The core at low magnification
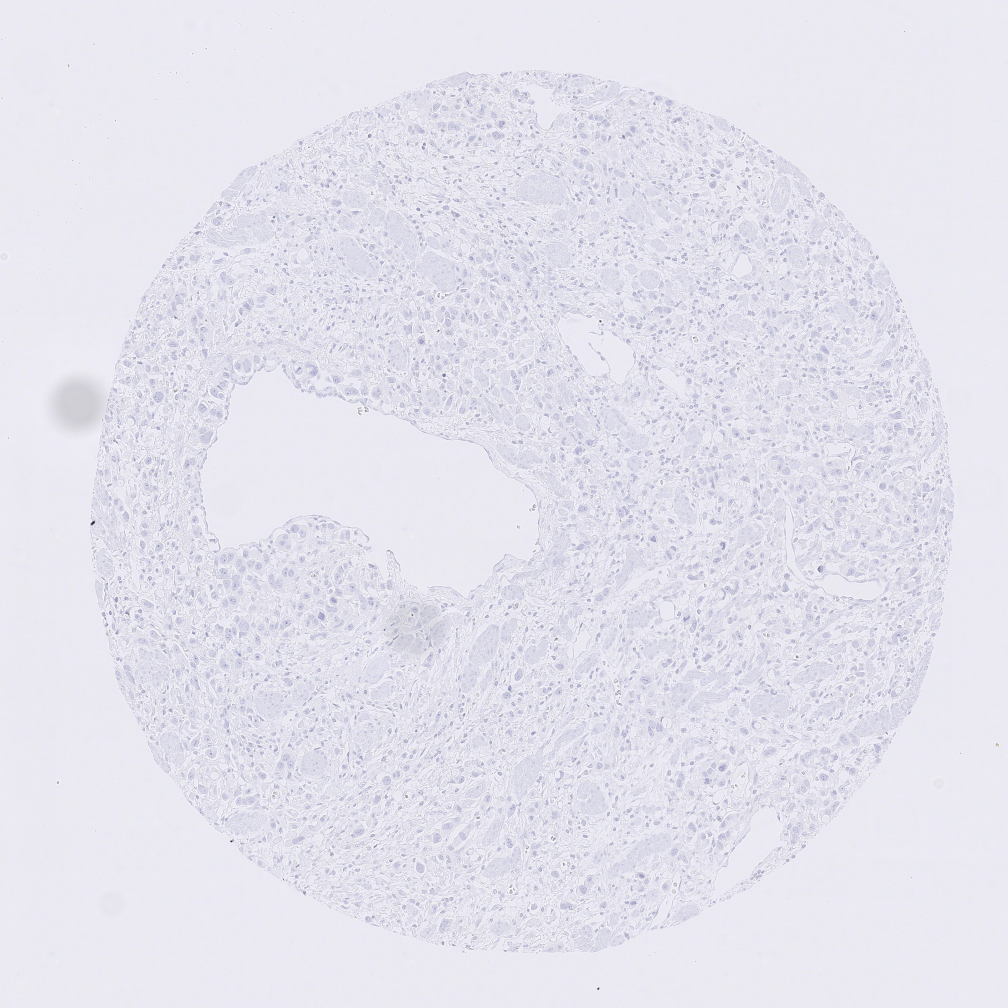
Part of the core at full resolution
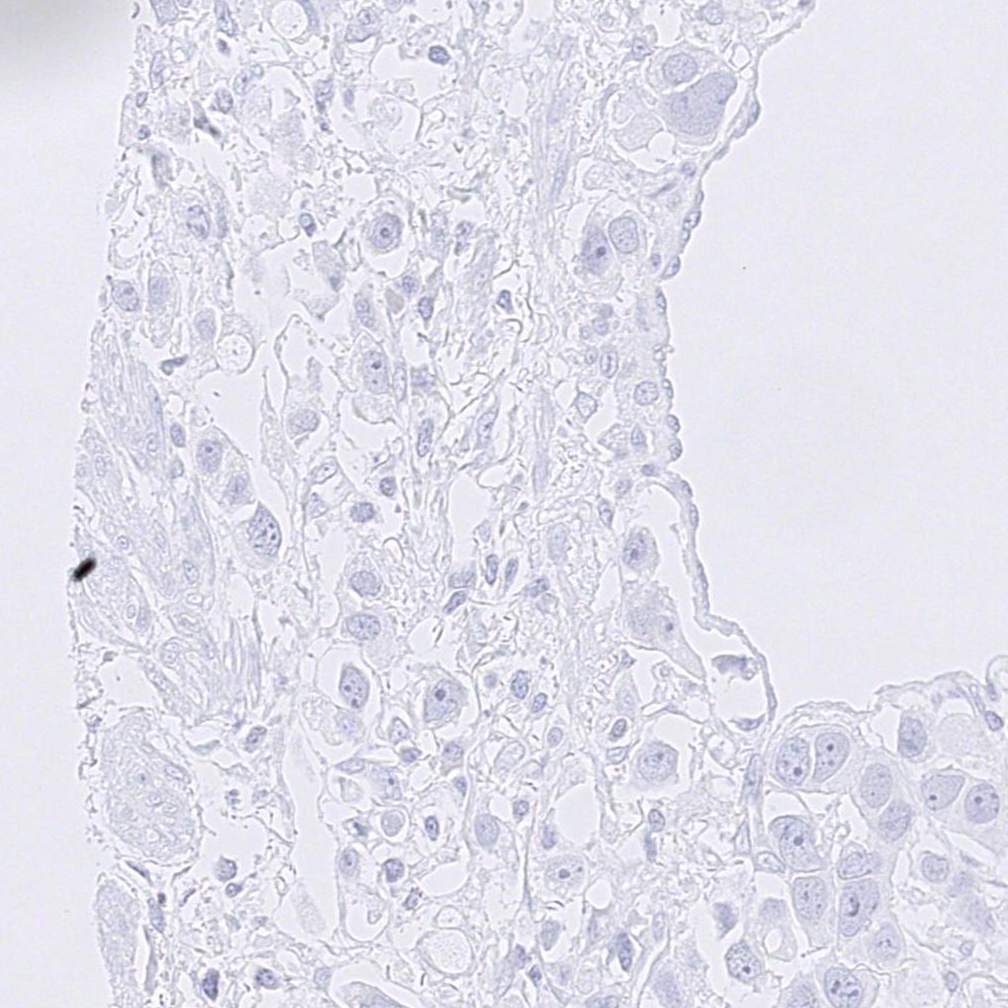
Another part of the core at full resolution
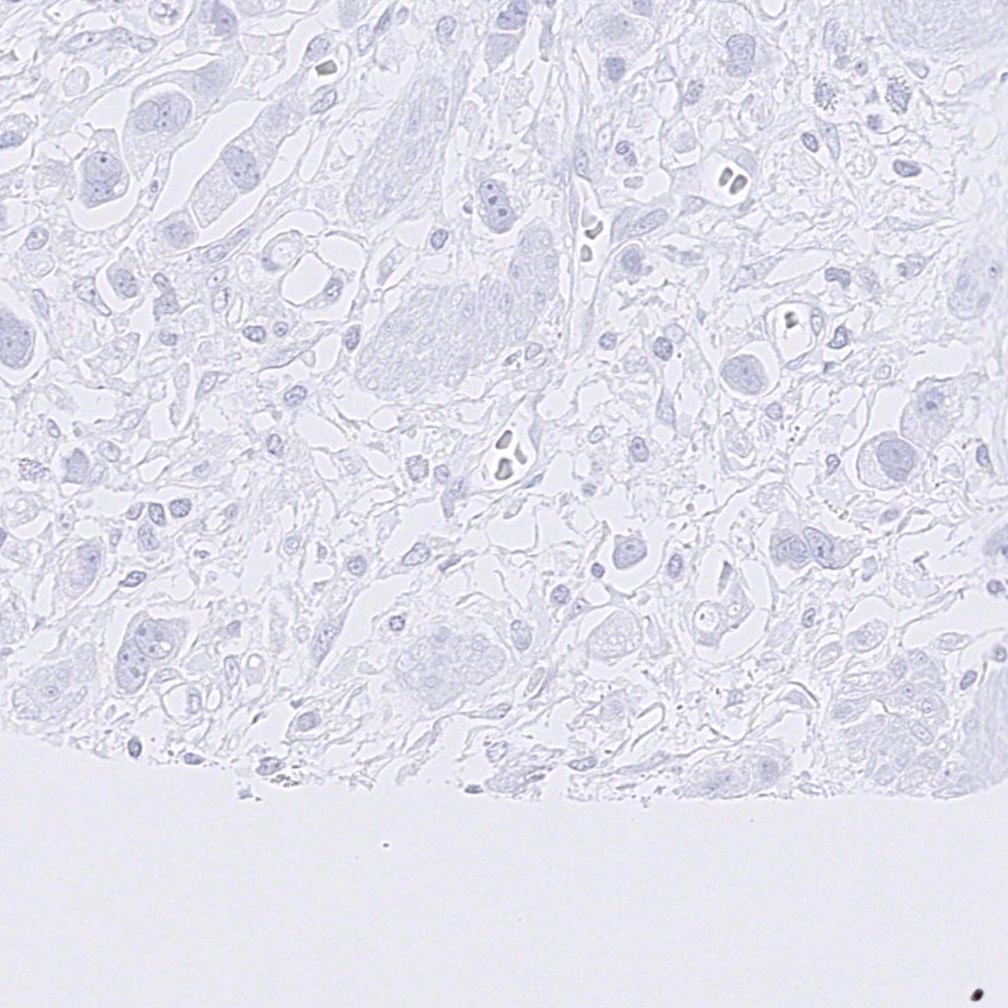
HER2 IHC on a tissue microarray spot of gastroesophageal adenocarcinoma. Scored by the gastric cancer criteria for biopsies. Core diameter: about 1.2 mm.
HER2 IHC score 0, defined as no membrane staining, or staining in fewer than 5 tumor cells. The result is negative.